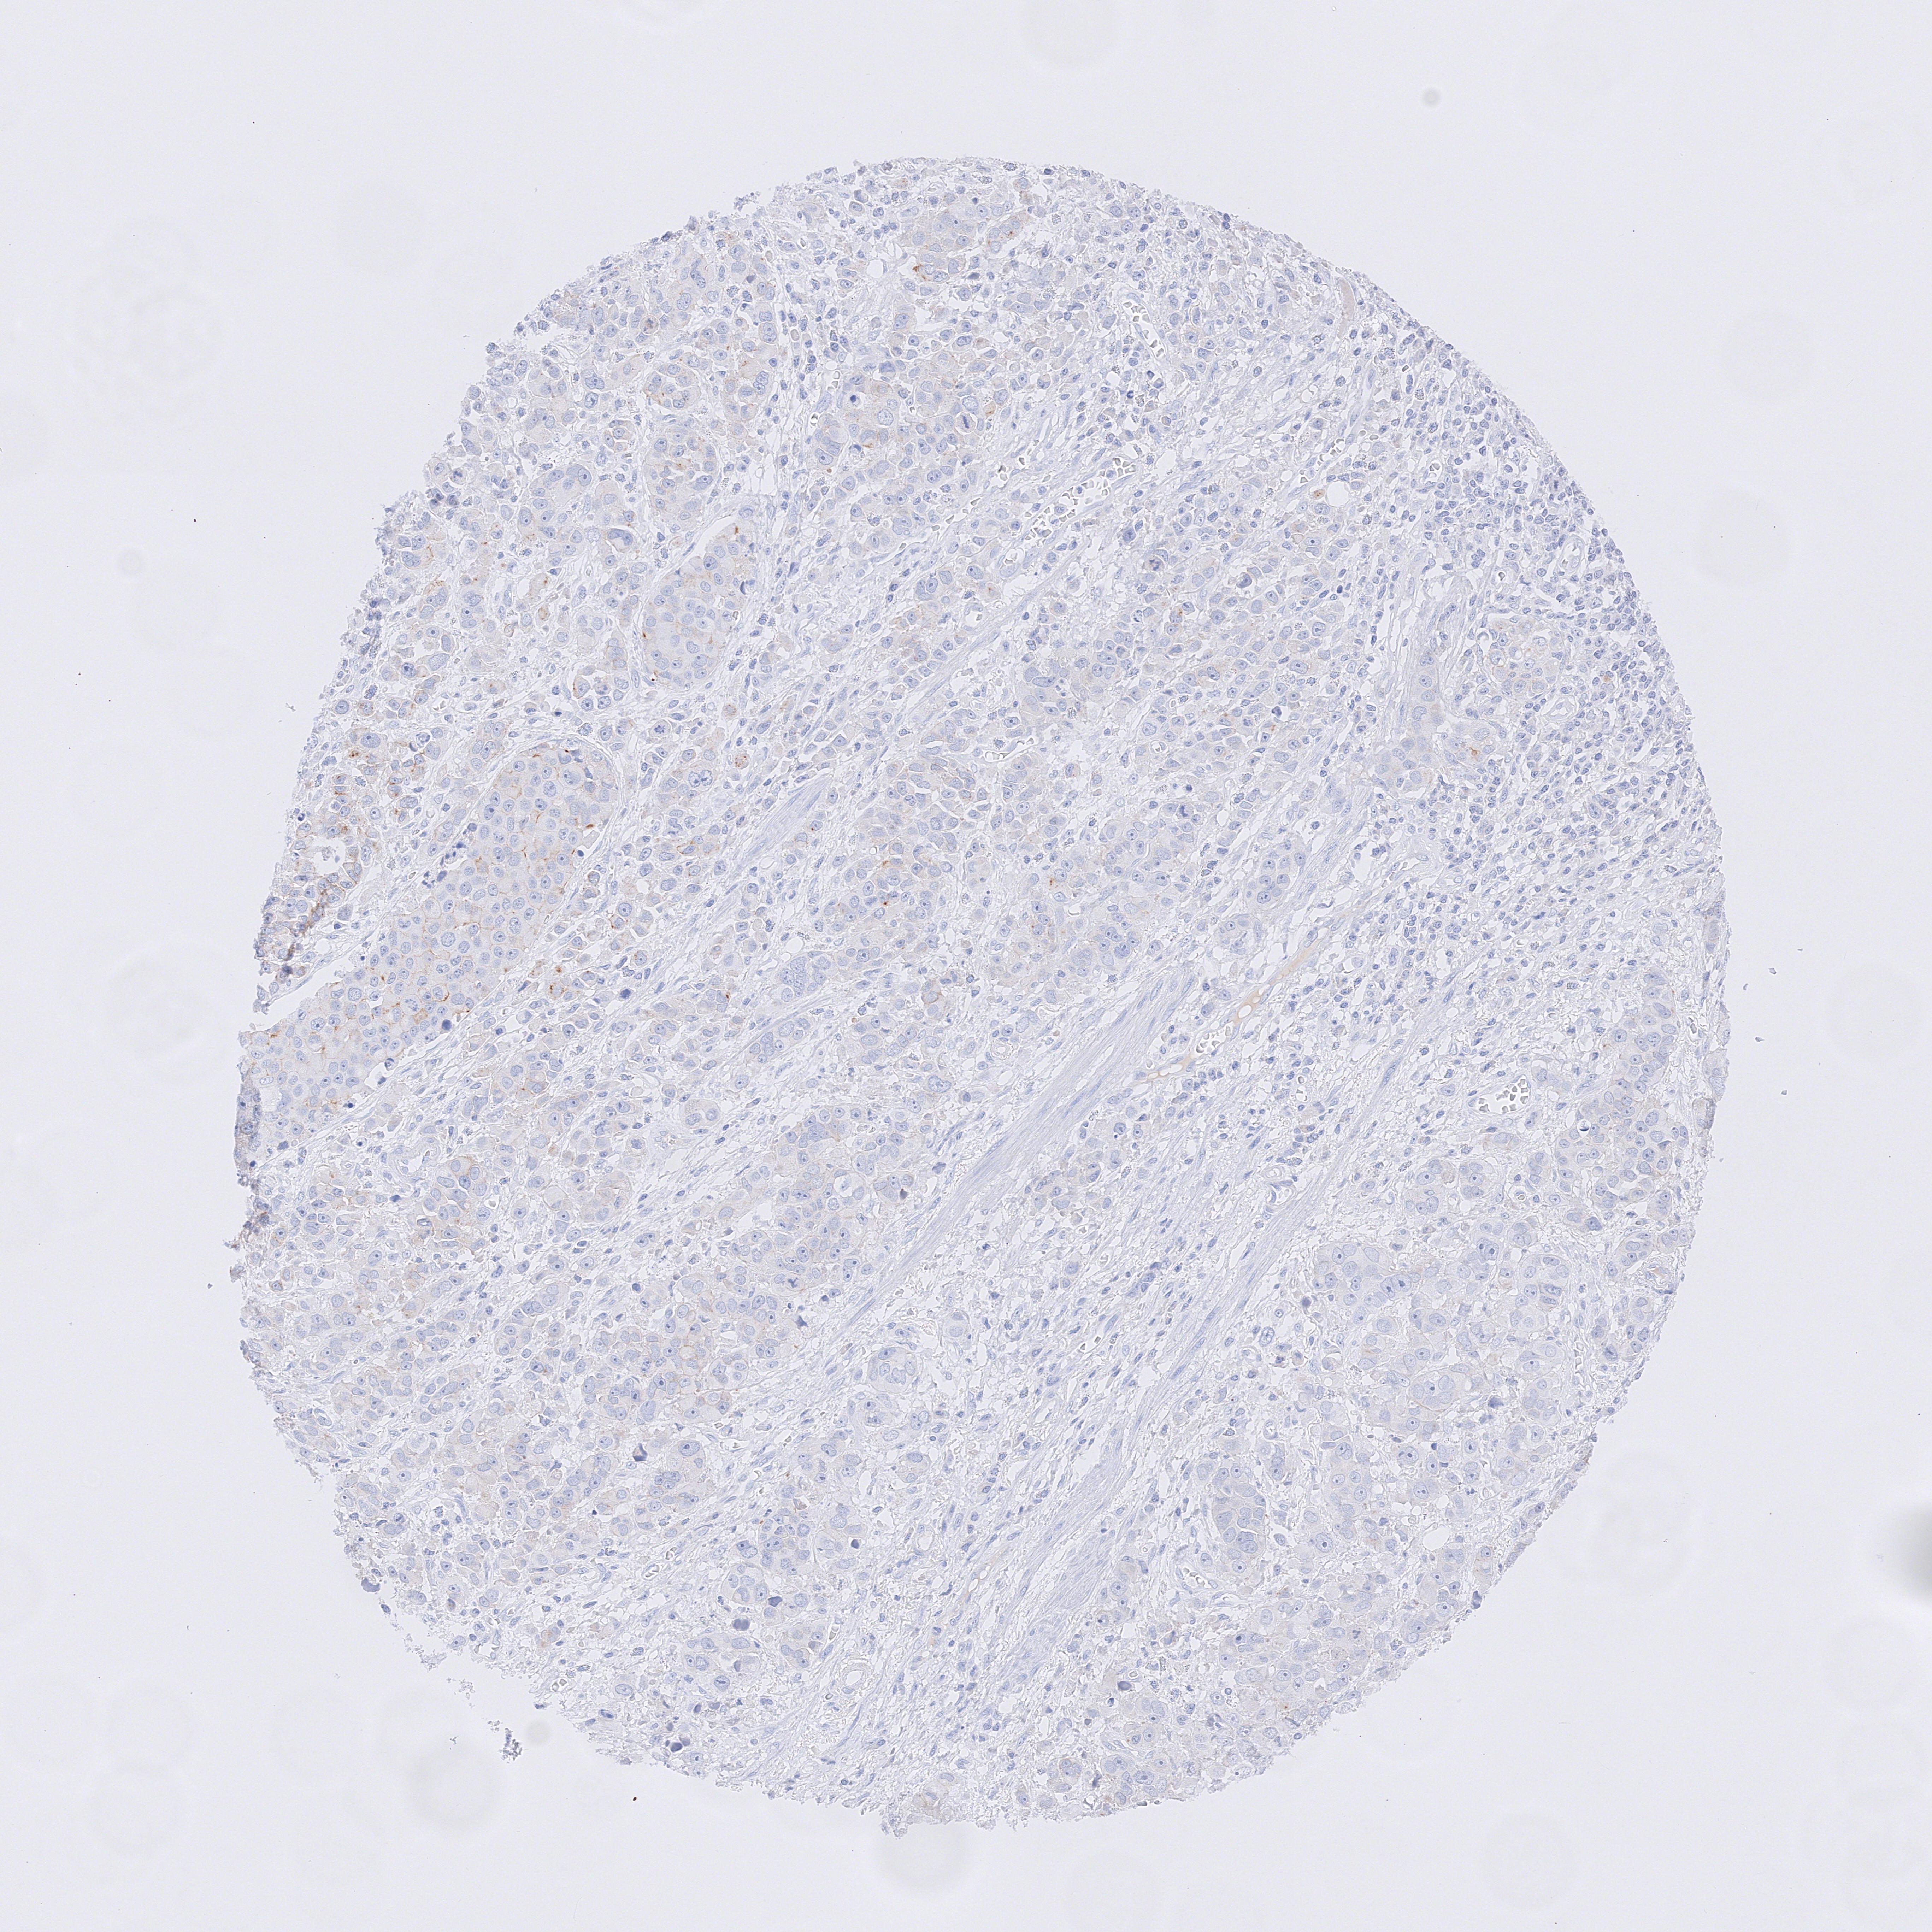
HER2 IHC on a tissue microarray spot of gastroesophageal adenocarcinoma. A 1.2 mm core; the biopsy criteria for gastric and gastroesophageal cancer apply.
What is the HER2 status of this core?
HER2 status: negative.